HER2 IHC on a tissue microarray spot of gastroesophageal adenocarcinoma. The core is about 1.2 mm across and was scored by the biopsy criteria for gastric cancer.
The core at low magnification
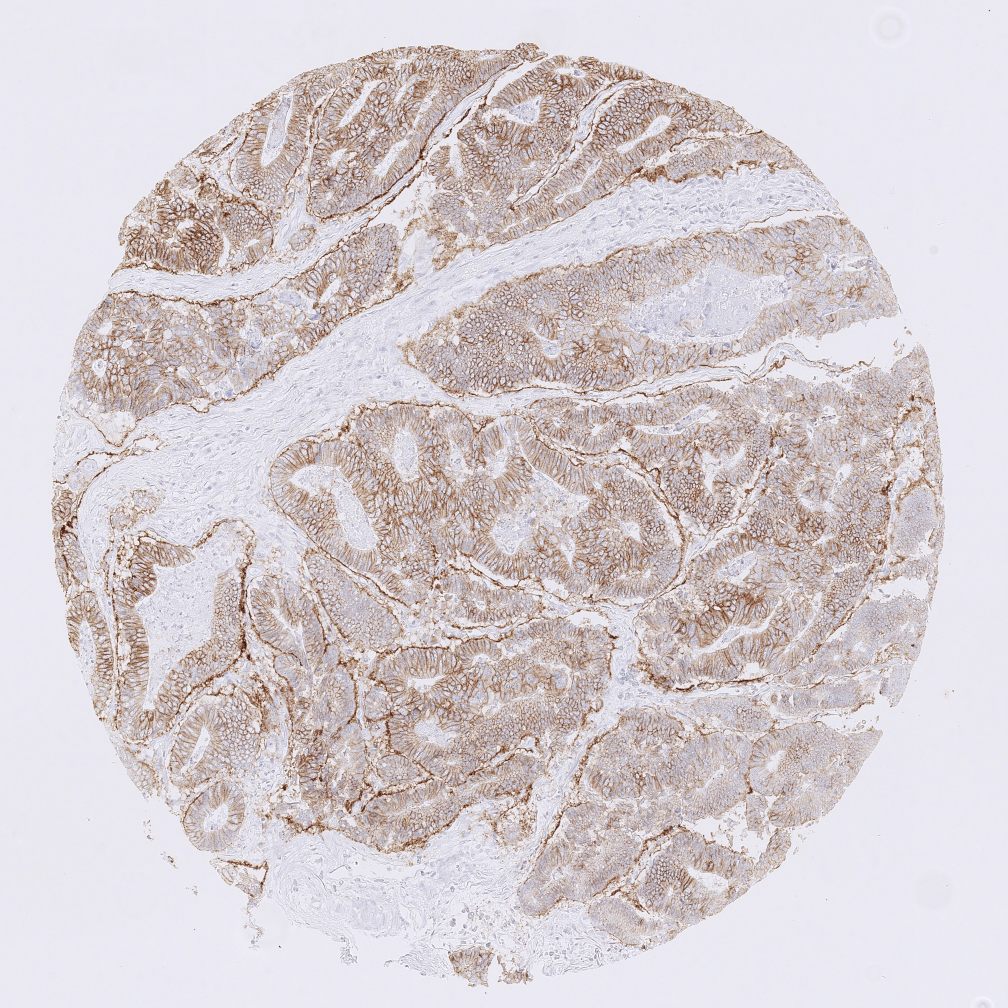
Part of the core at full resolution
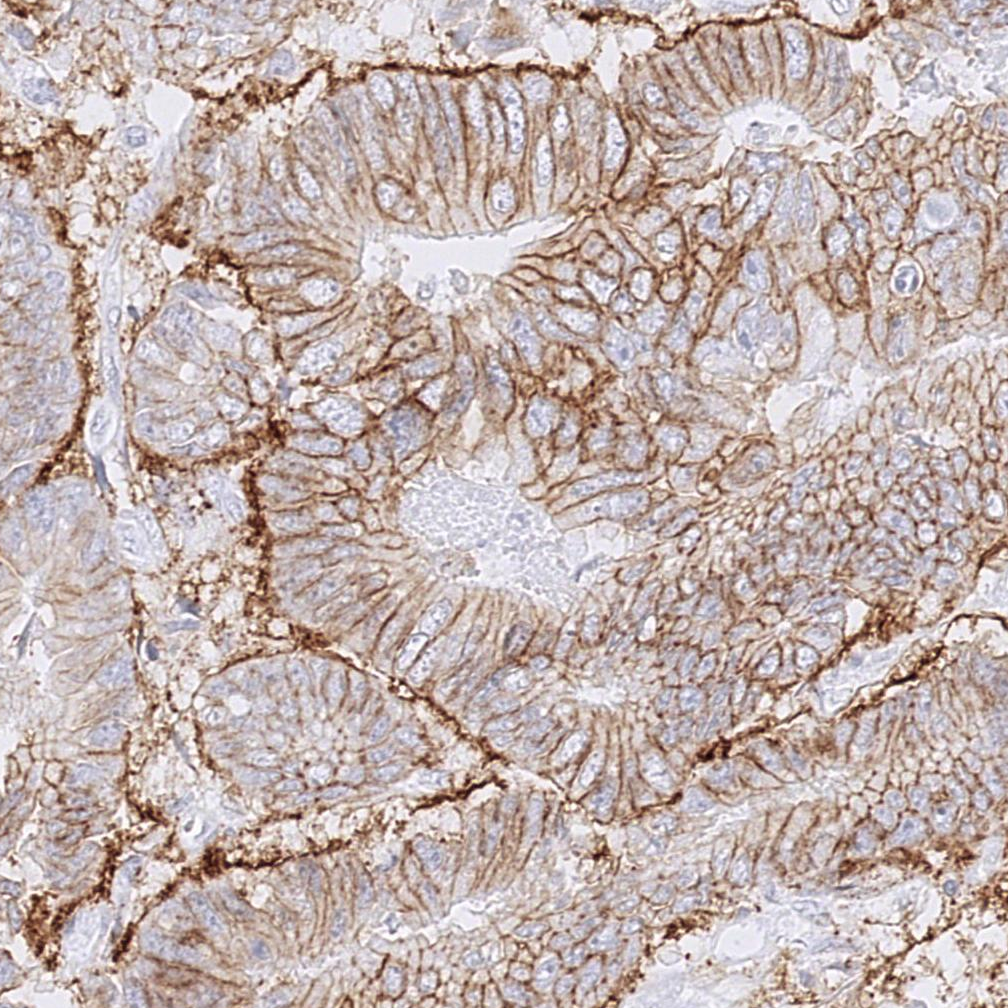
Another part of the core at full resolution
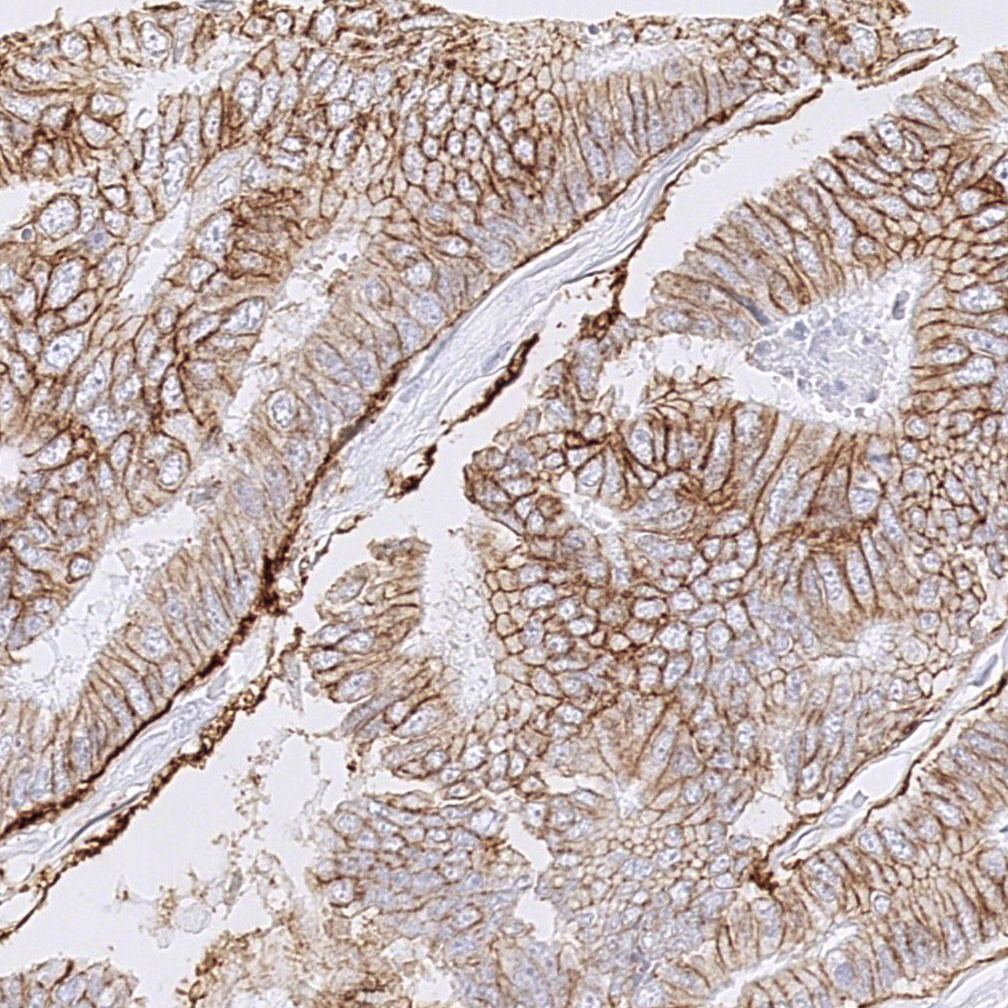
HER2 IHC score 3+, positive.